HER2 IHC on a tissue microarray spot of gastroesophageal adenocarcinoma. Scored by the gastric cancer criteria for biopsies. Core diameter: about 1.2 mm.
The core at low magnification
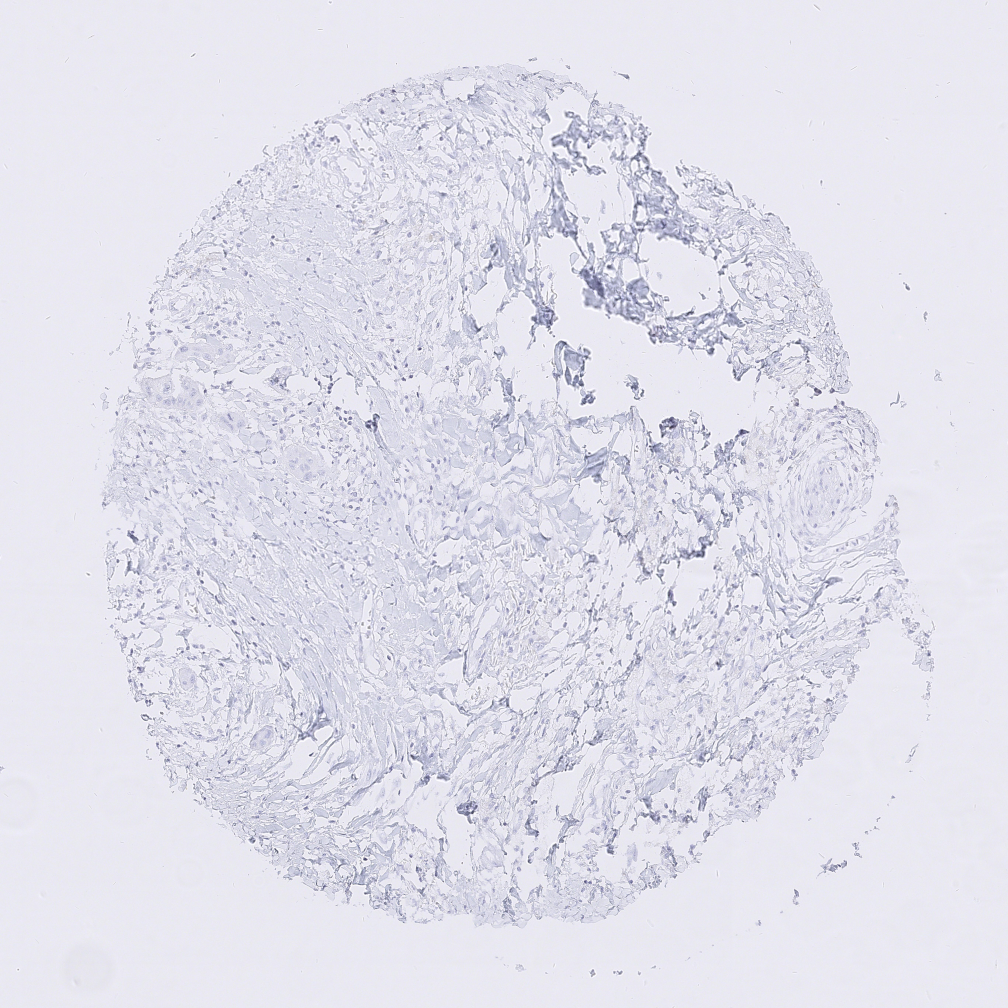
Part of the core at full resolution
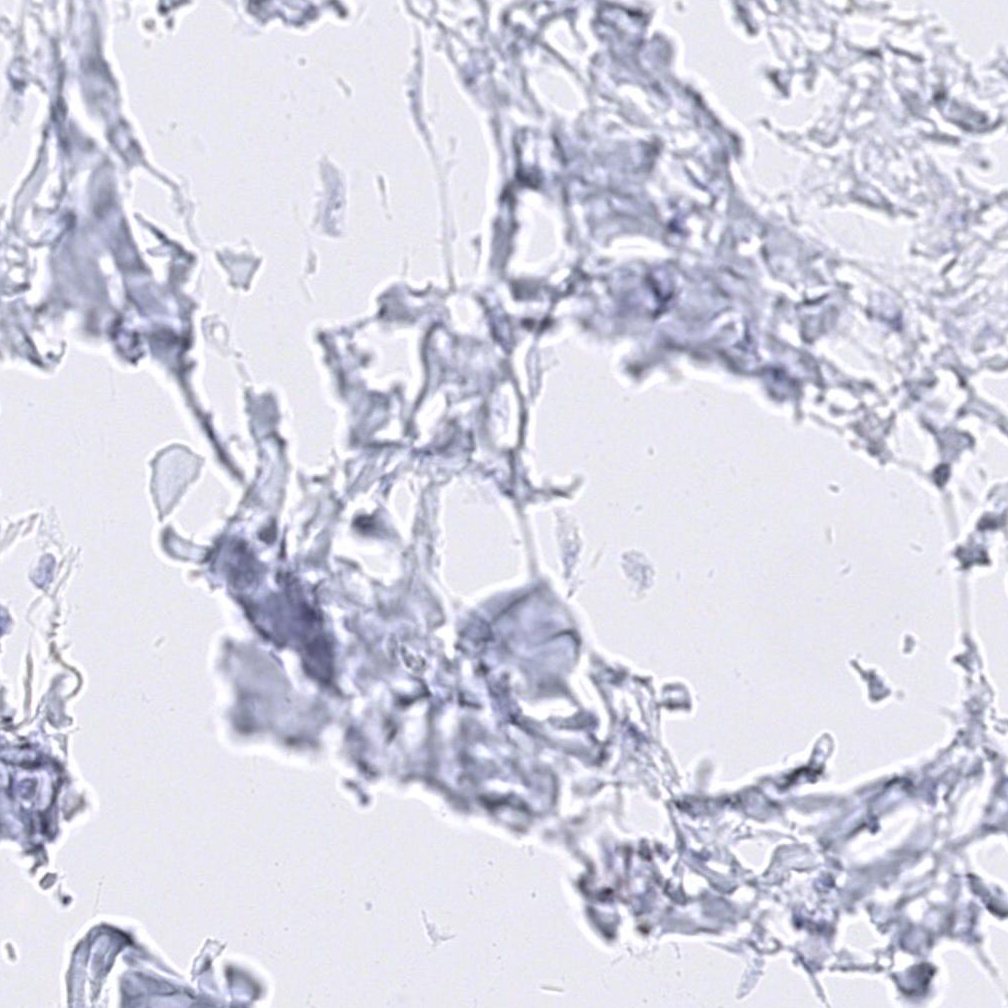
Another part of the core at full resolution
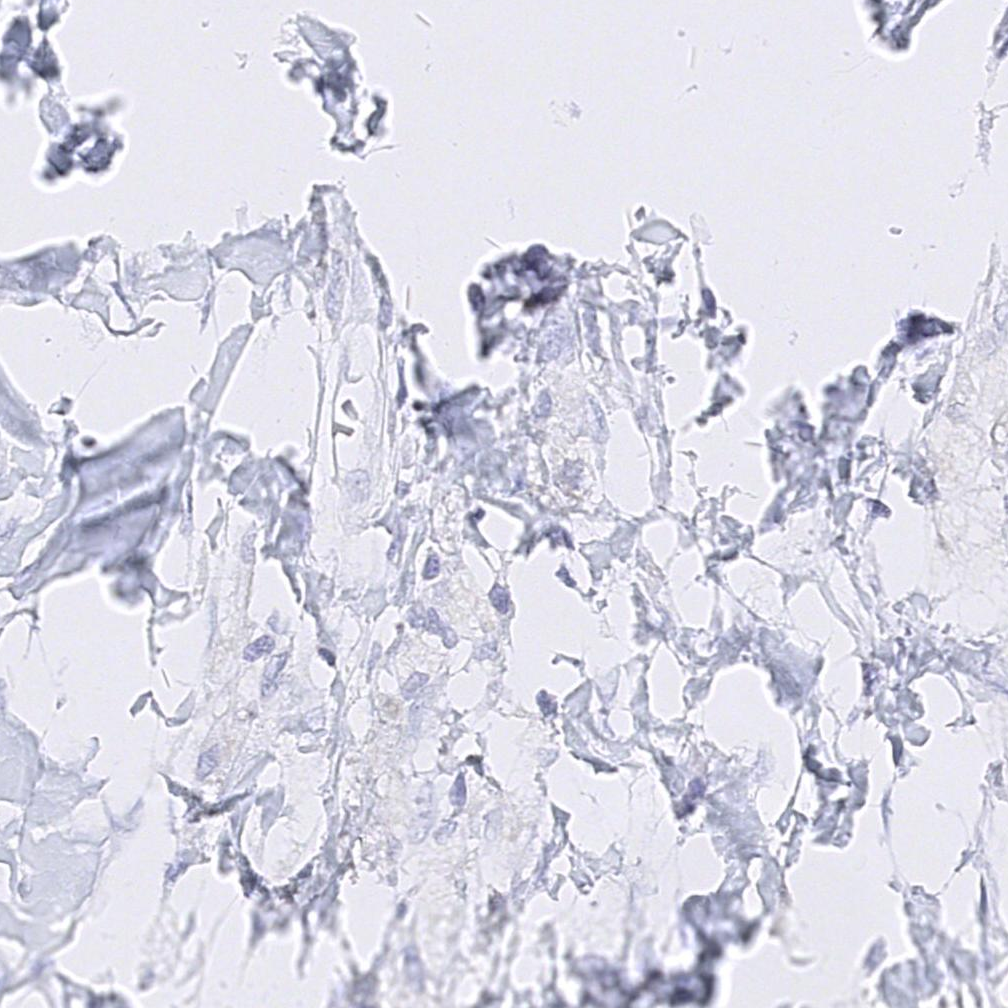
IHC score: 0
Interpretation: negative